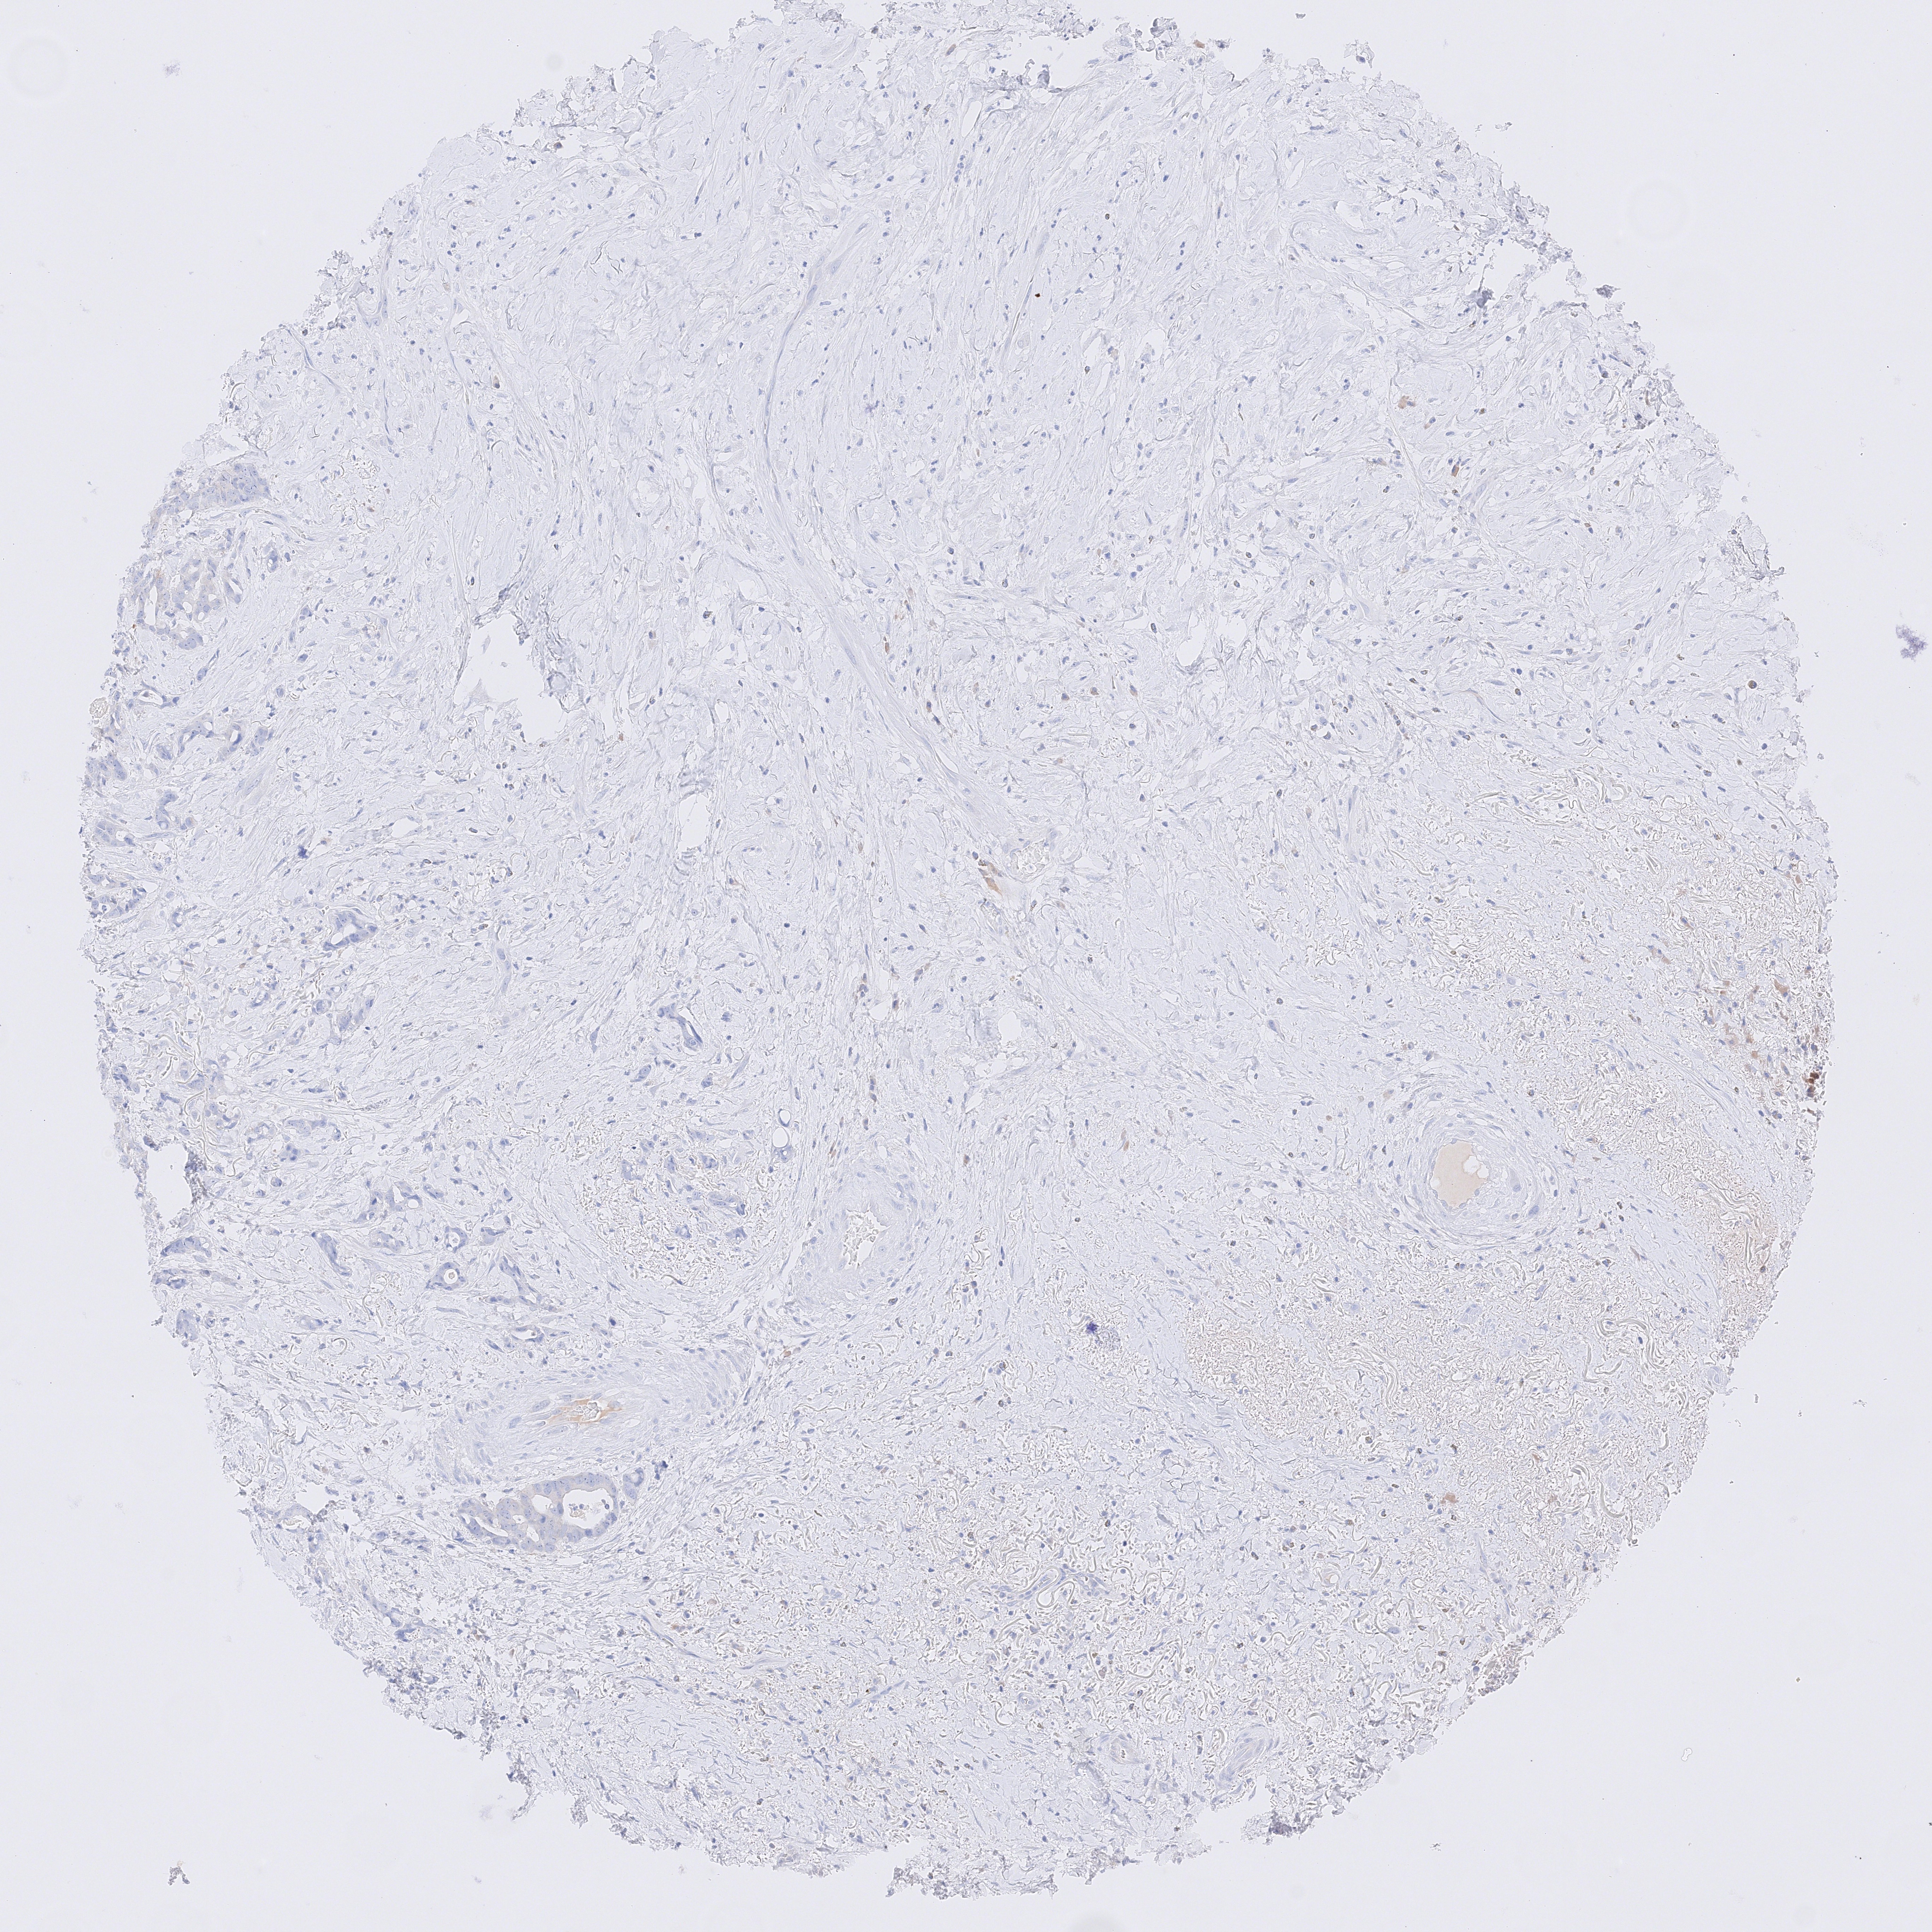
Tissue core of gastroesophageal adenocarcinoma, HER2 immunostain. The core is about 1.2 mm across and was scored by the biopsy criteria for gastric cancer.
HER2 status: negative.